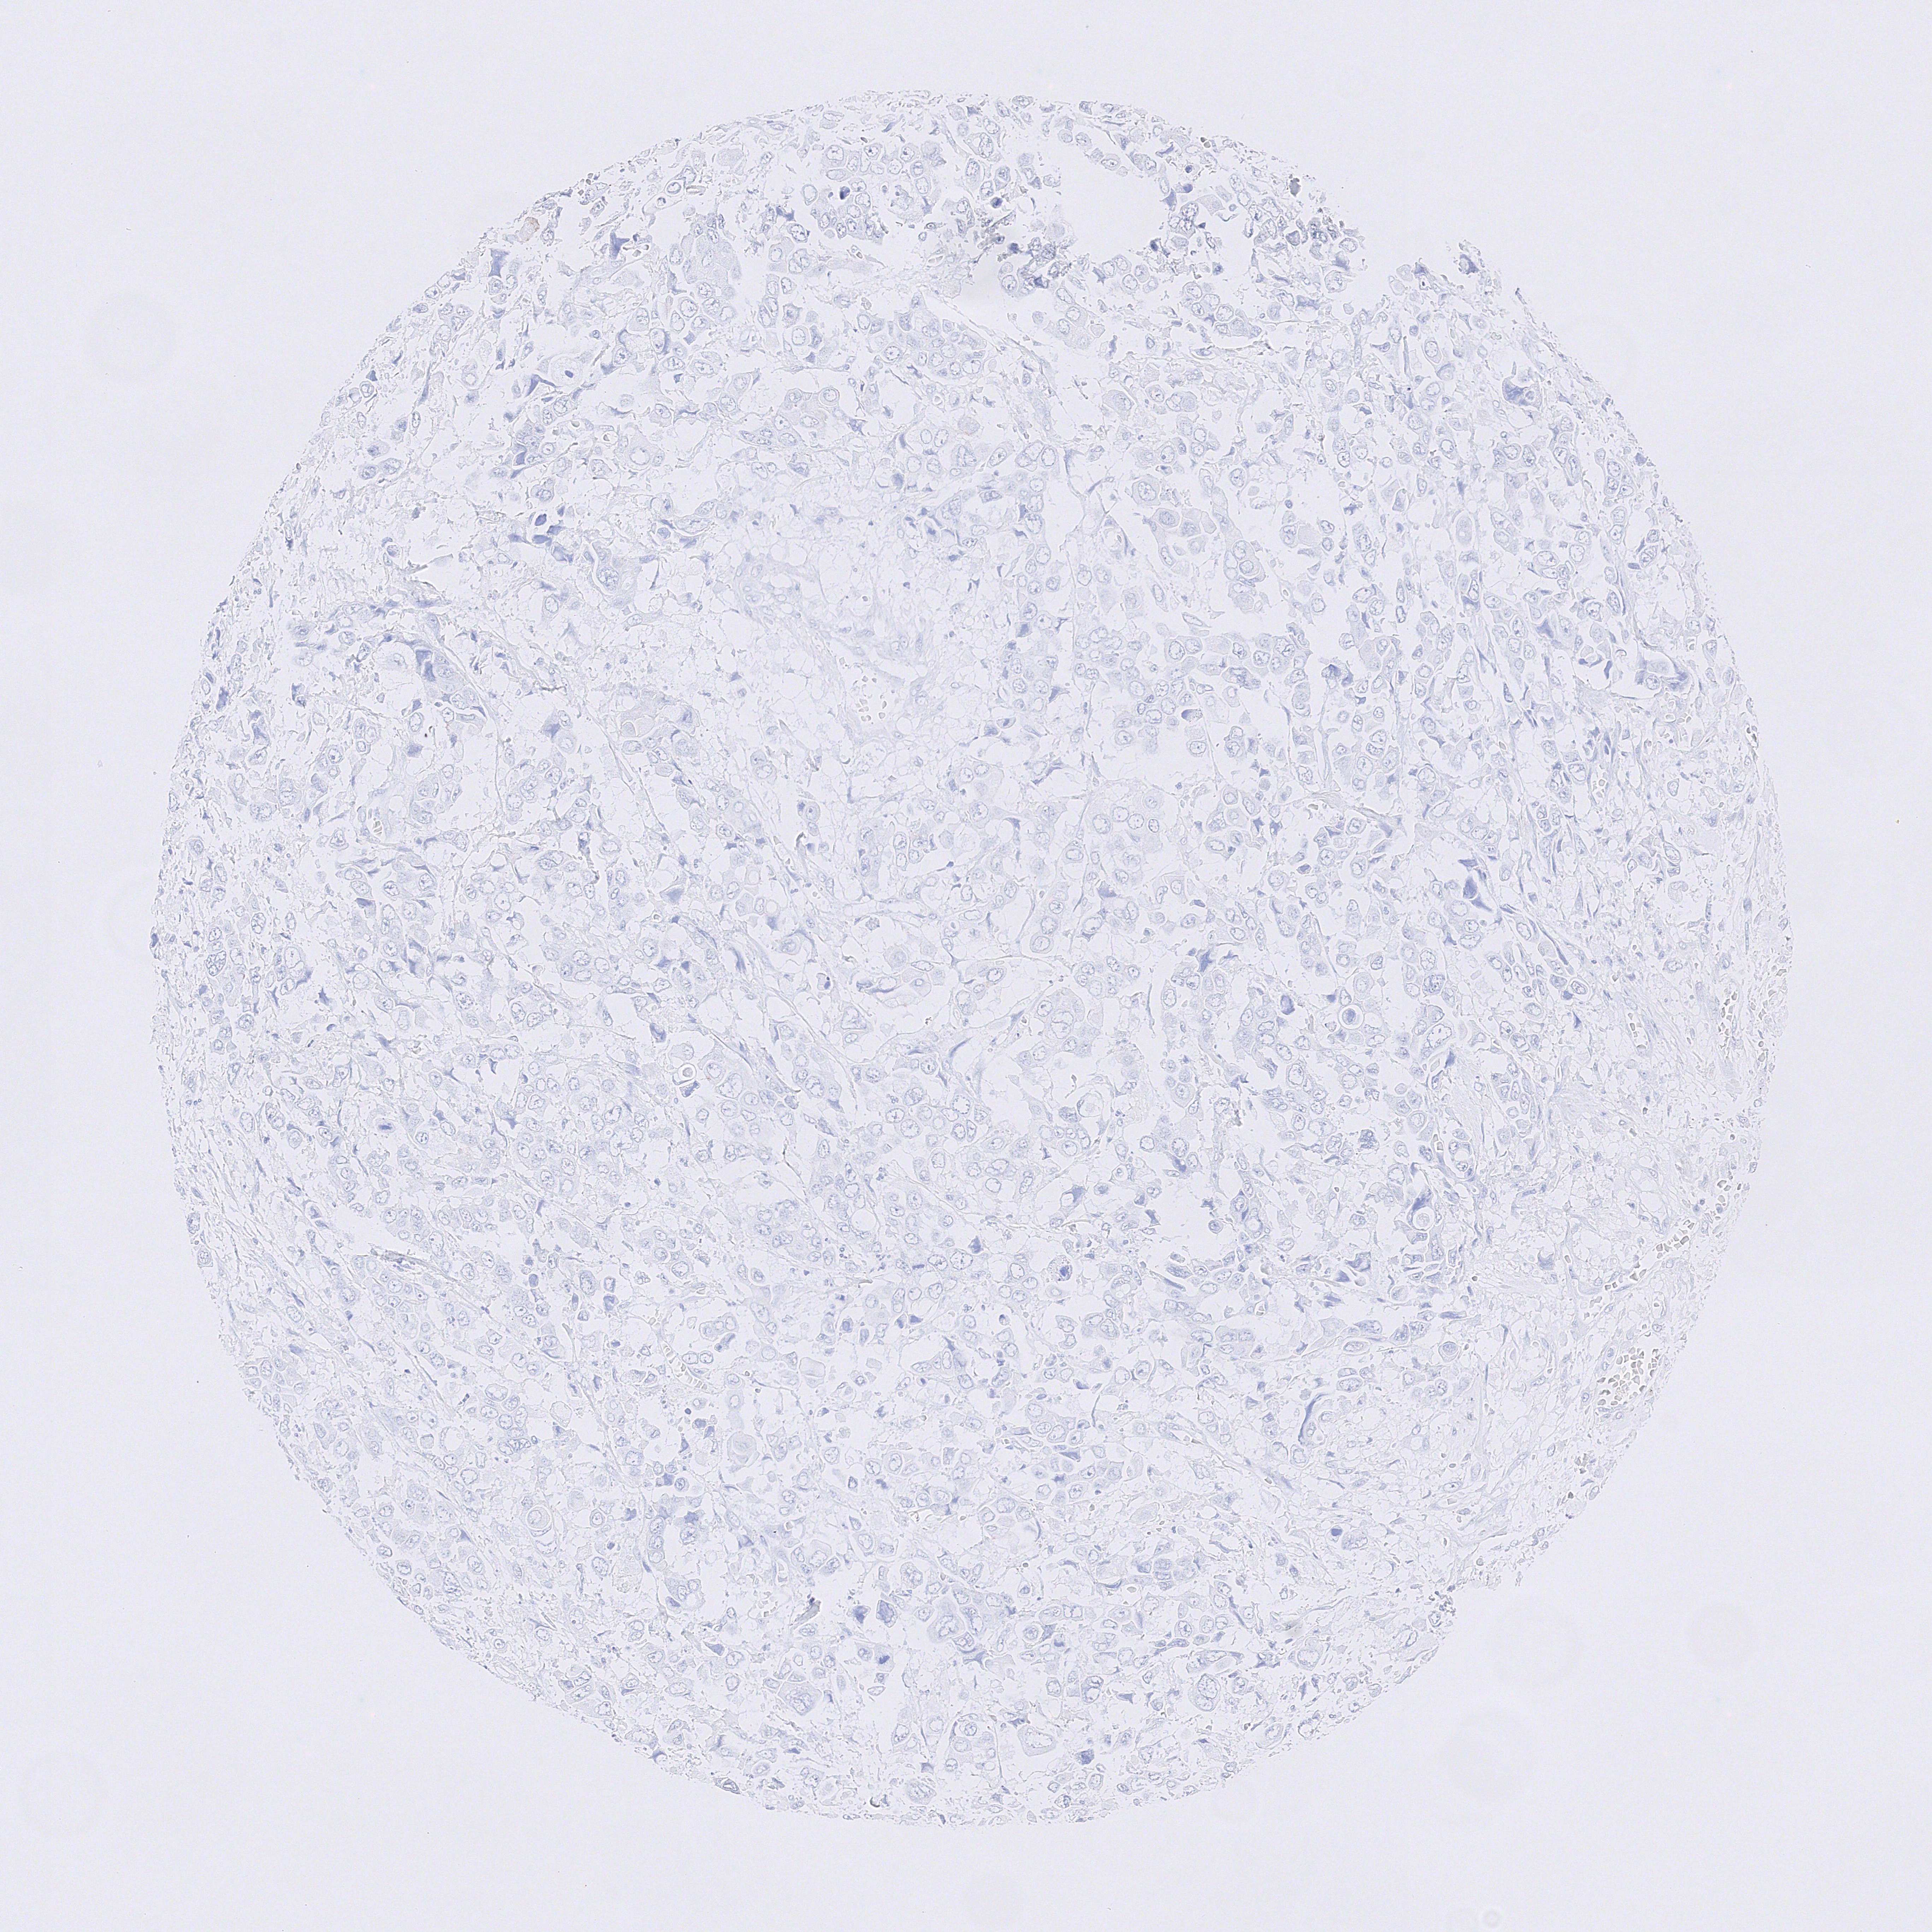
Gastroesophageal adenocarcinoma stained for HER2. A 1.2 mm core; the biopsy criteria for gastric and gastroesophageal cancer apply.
HER2 IHC score: 0, negative. This score means no group of 5 or more tumor cells with membrane staining.